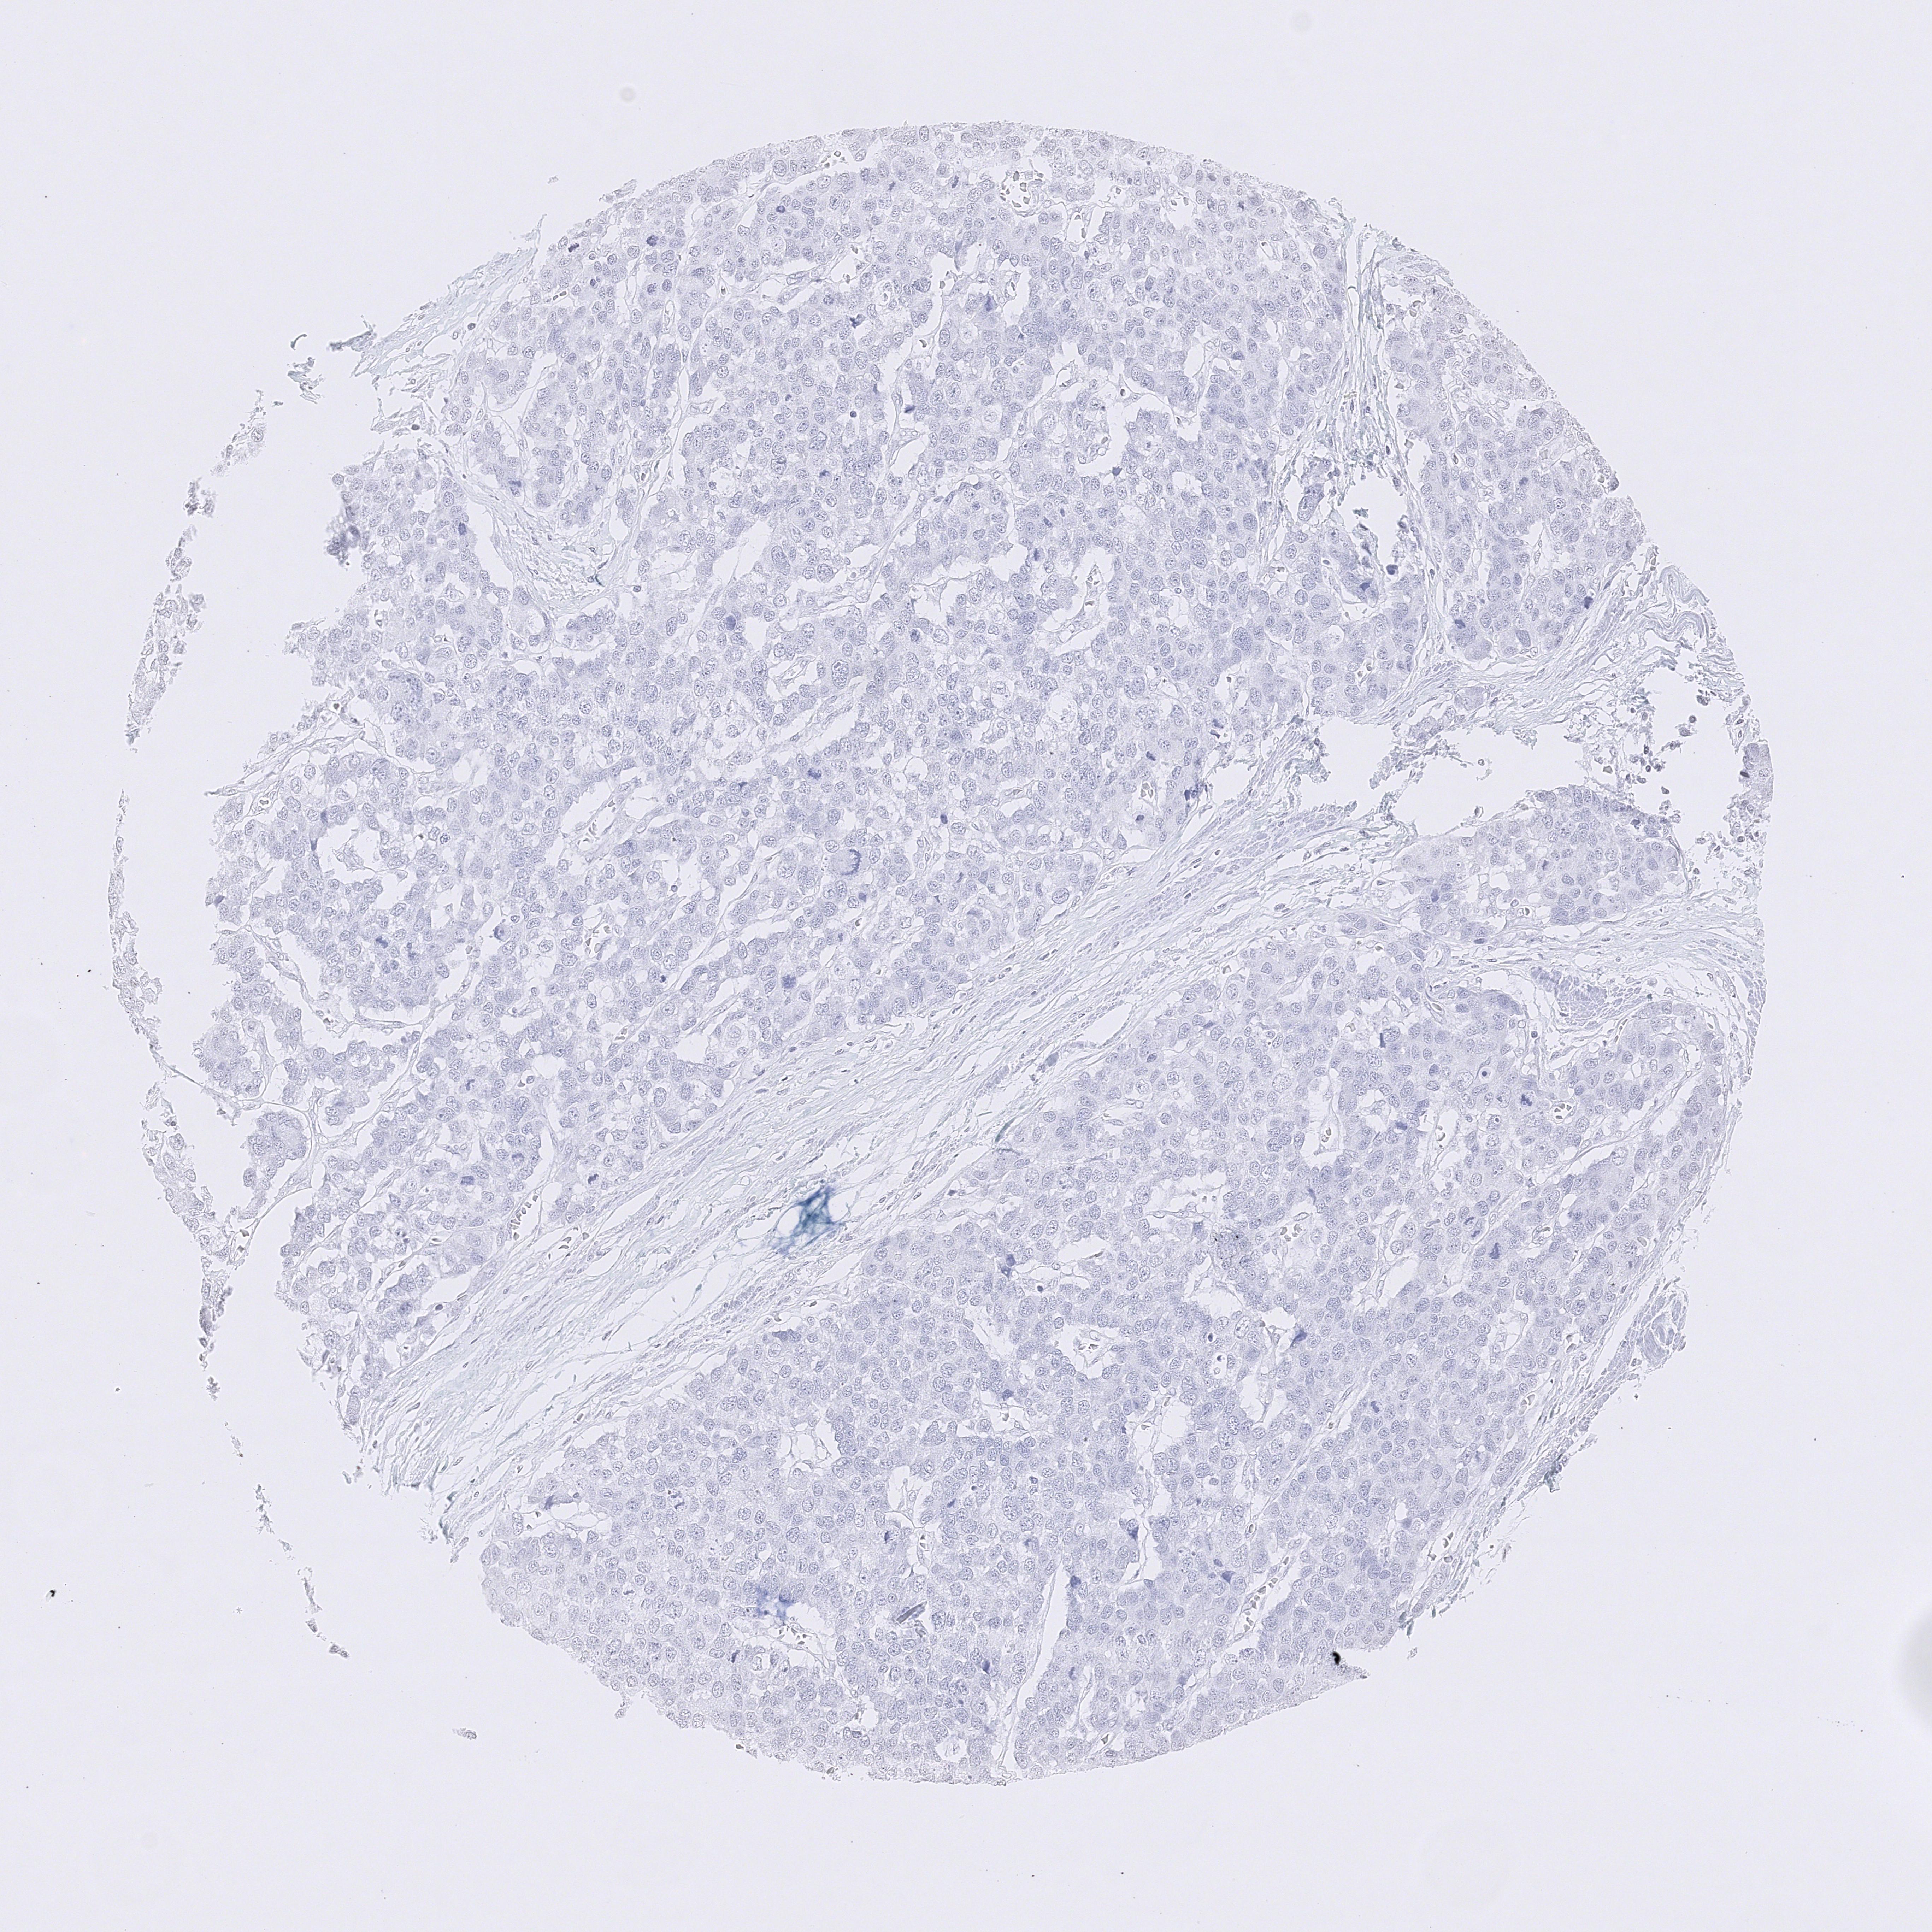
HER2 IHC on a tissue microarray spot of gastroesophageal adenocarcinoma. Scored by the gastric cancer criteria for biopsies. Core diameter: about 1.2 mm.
IHC score 0, defined as no group of 5 or more tumor cells with membrane staining. The result is negative.